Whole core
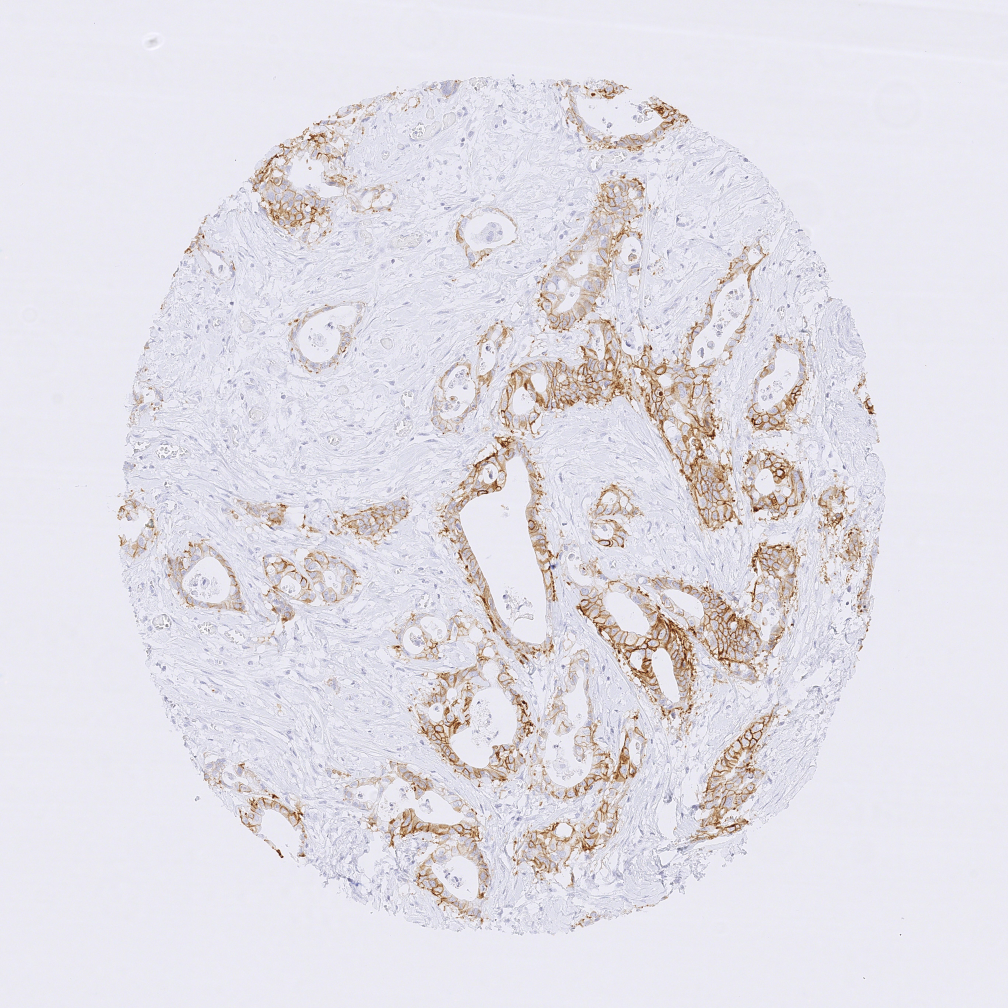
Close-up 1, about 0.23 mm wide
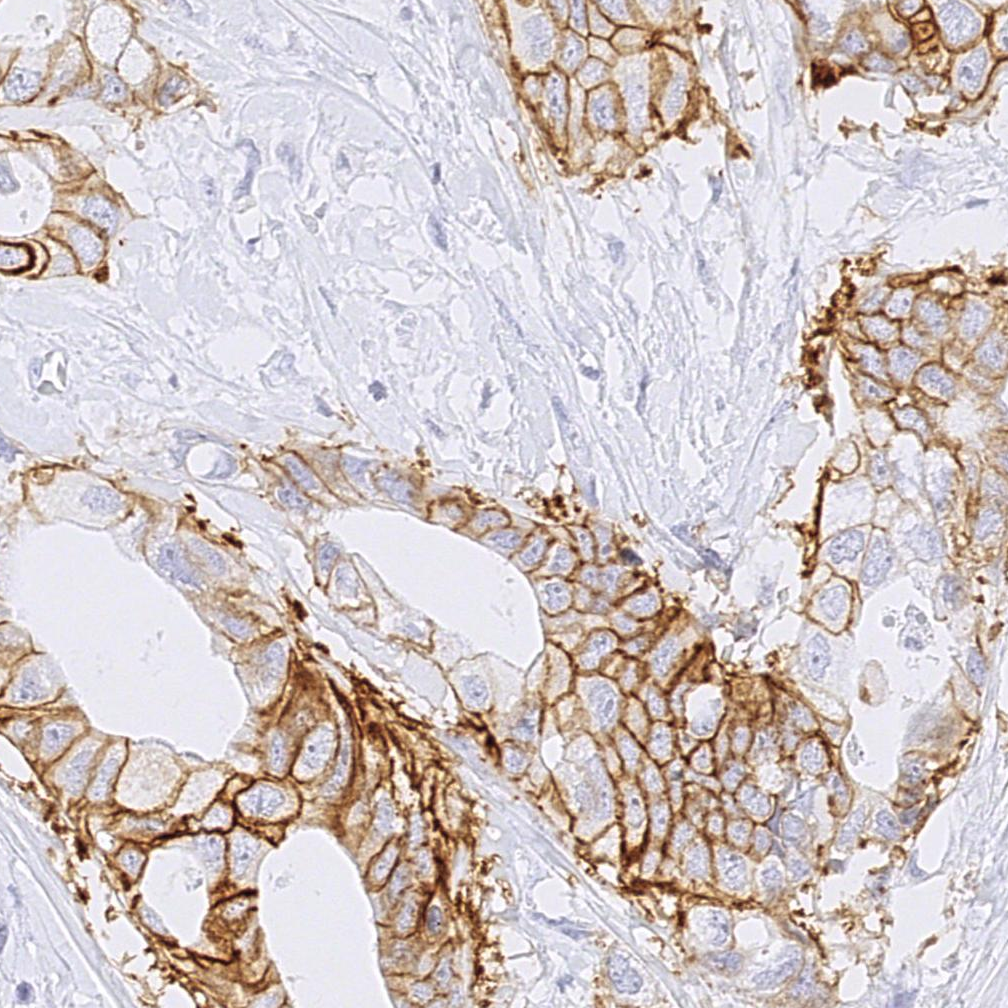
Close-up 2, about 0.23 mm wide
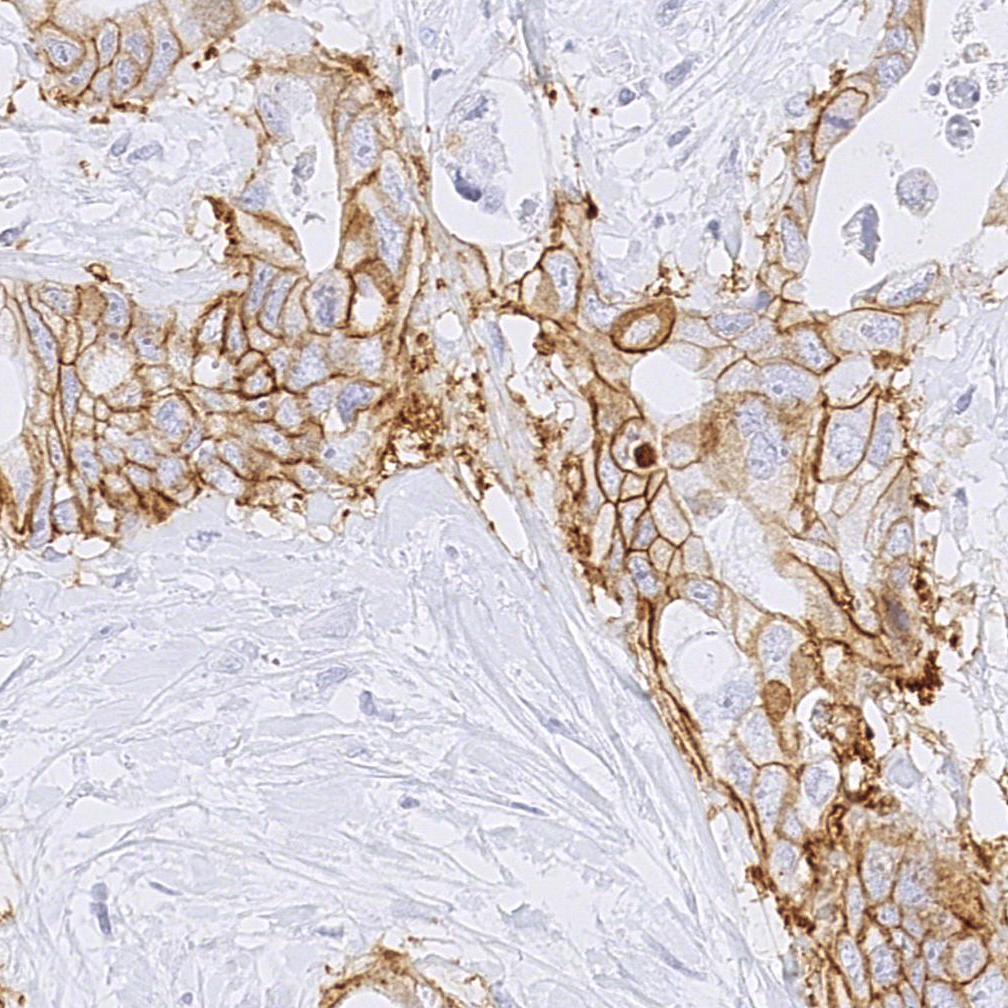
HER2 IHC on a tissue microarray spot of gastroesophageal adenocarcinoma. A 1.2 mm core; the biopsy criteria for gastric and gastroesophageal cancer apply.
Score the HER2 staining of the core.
HER2 IHC score: 3+, positive. This score means strong complete, basolateral or lateral membrane staining in a group of at least 5 tumor cells.